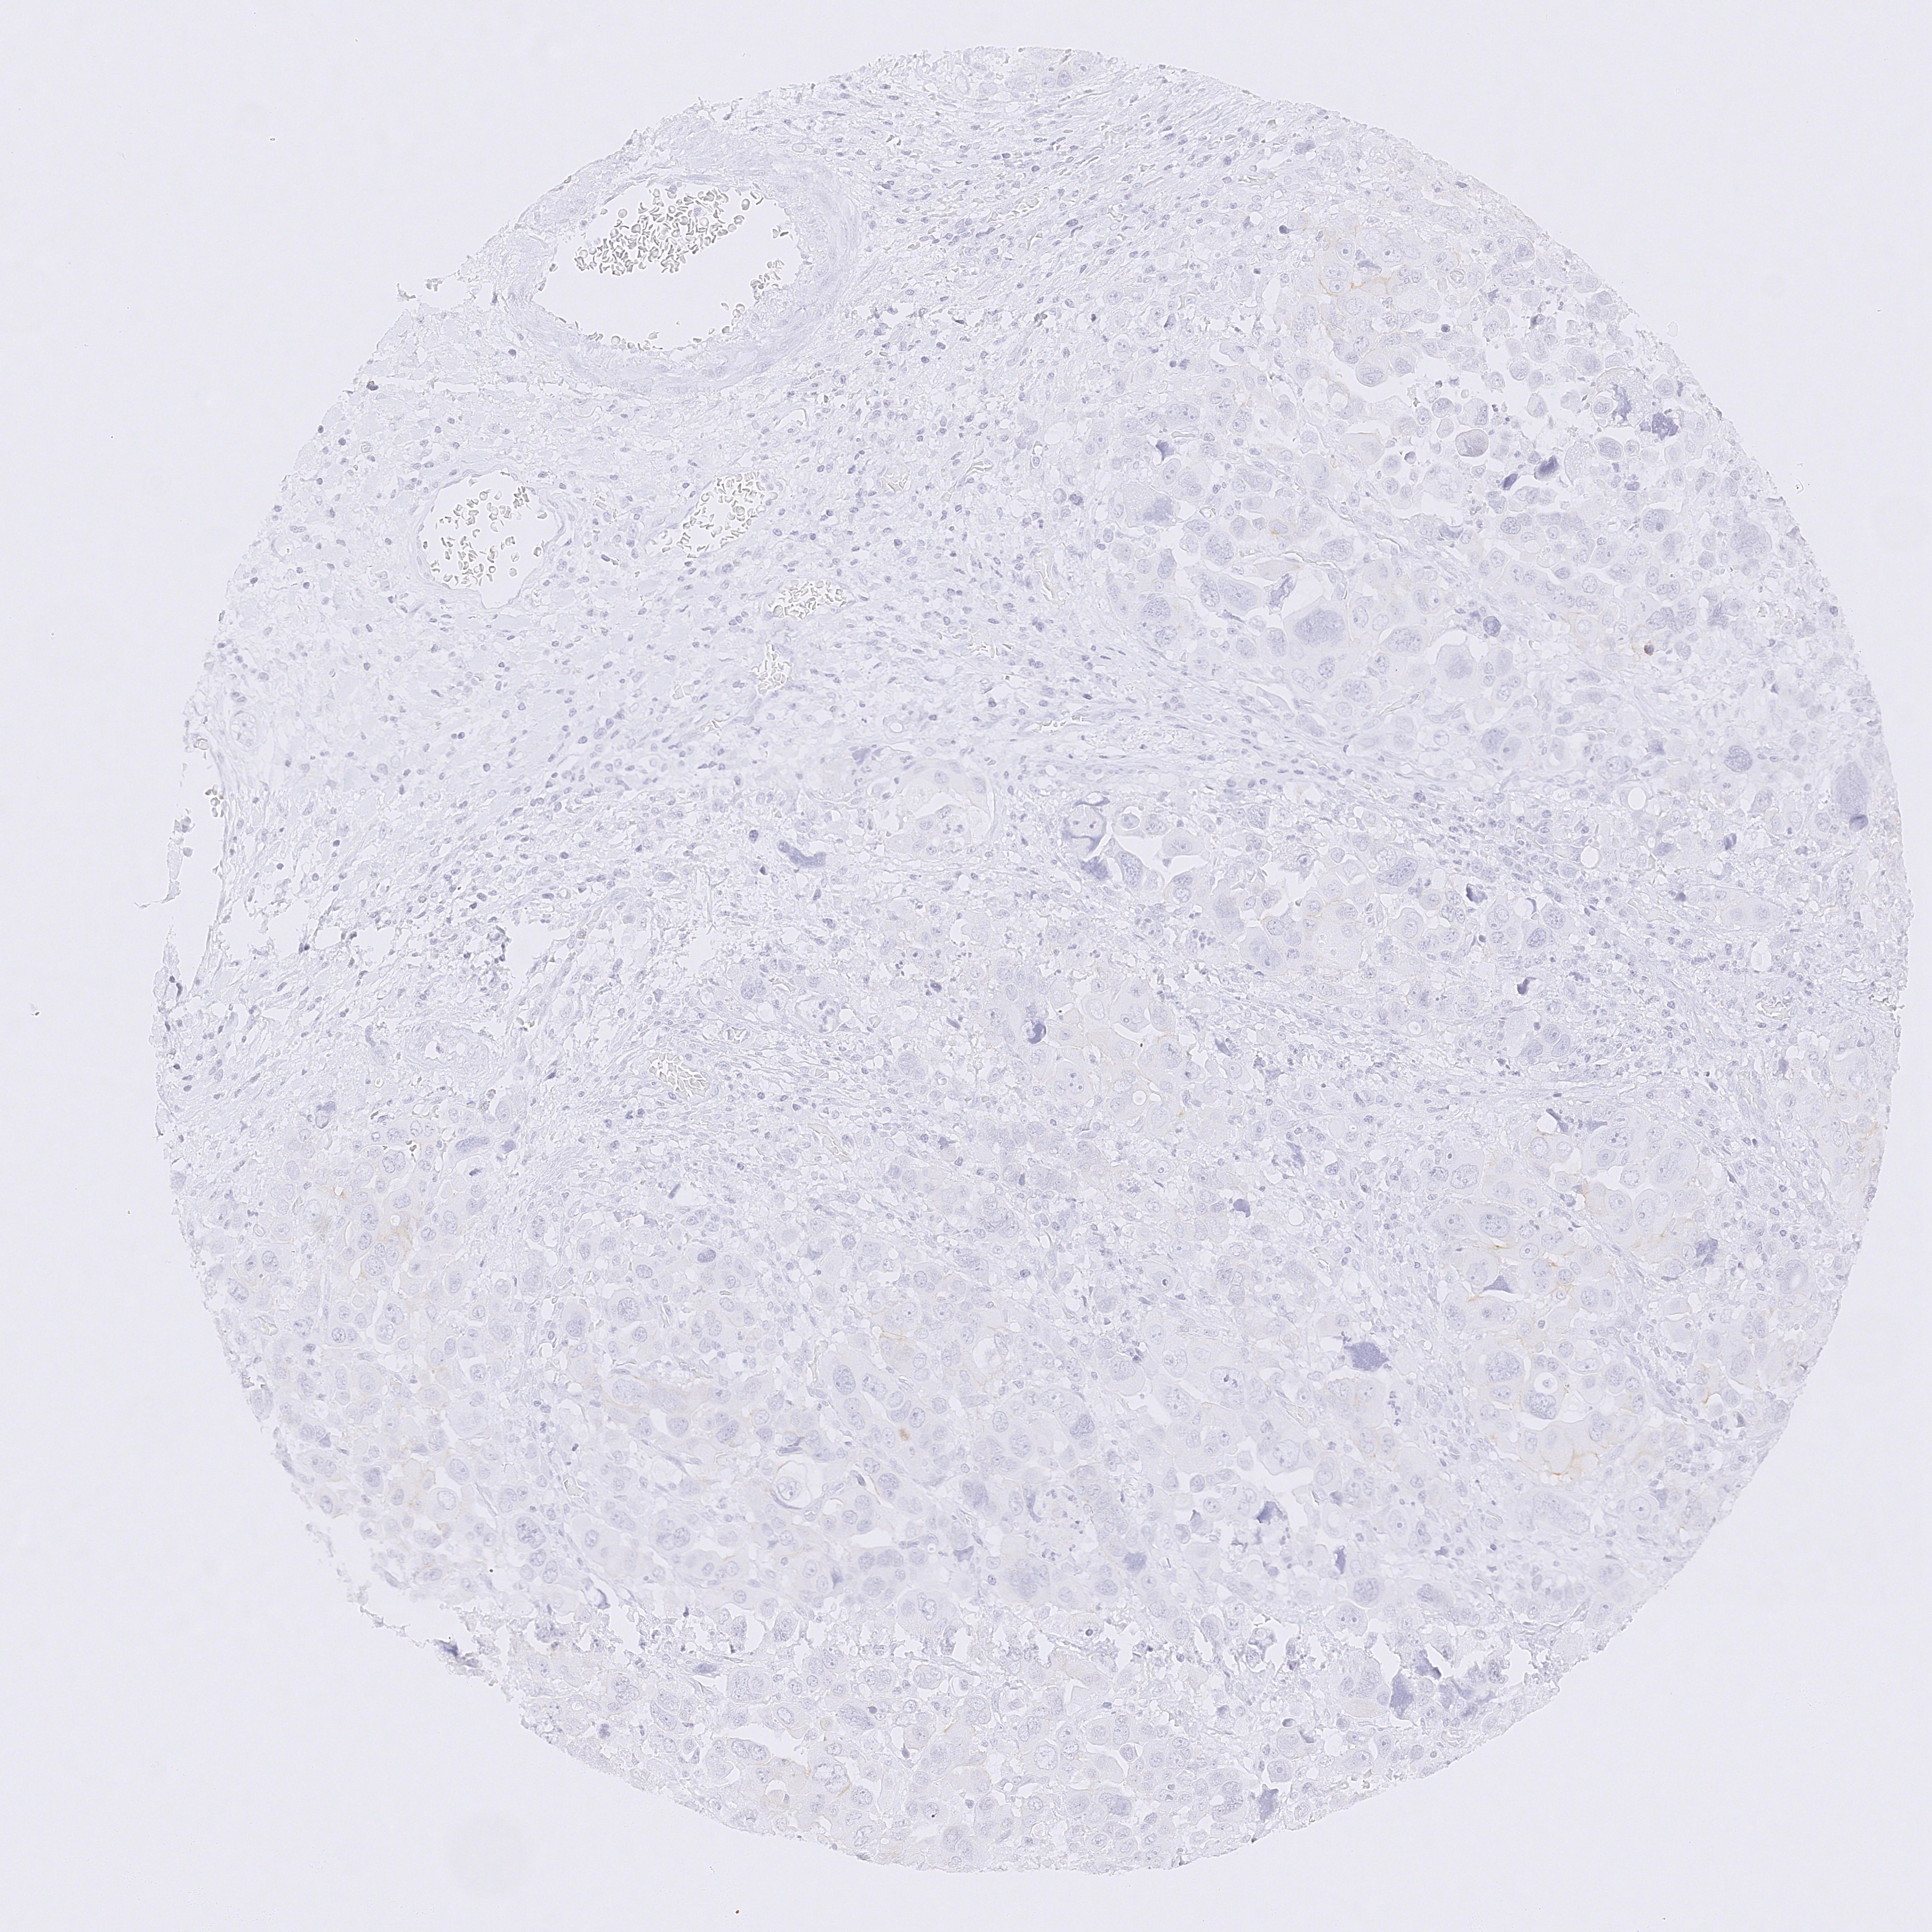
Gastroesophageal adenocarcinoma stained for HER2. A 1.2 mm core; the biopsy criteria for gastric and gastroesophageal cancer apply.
HER2 score: 0
Interpretation: negative